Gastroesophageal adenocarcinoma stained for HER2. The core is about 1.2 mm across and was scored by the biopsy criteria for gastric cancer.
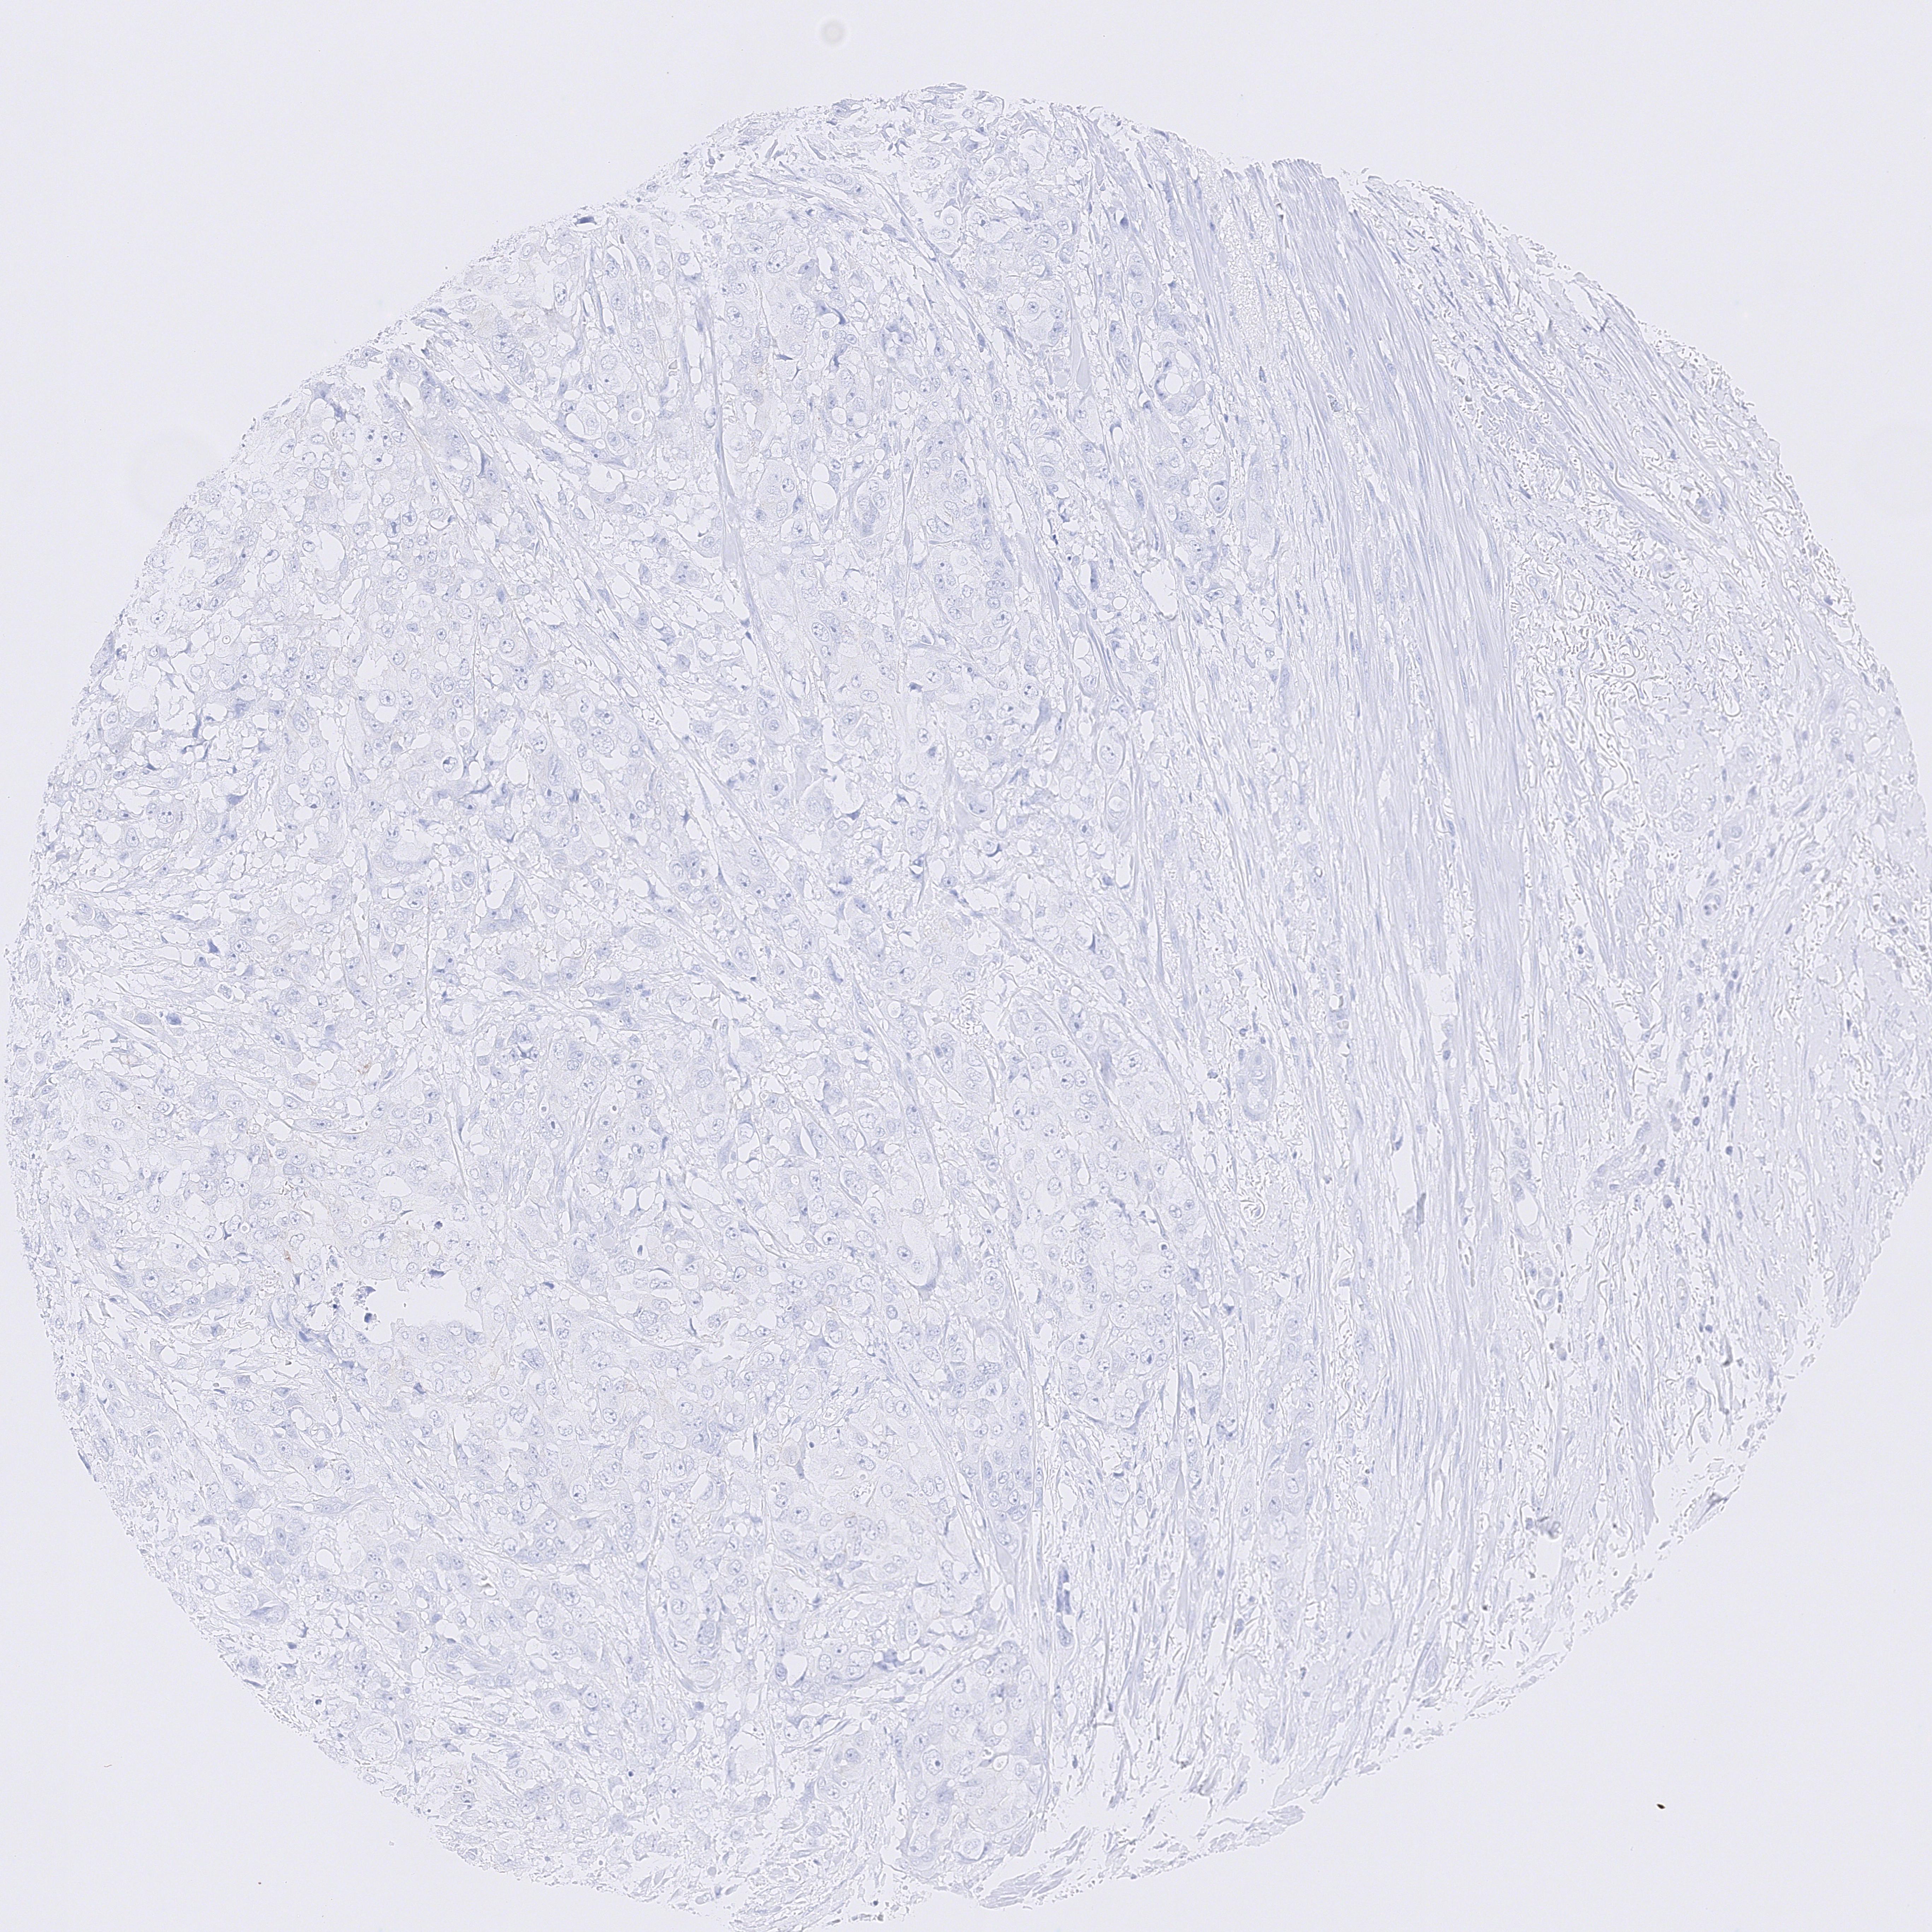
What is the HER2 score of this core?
Score 0, which is negative.